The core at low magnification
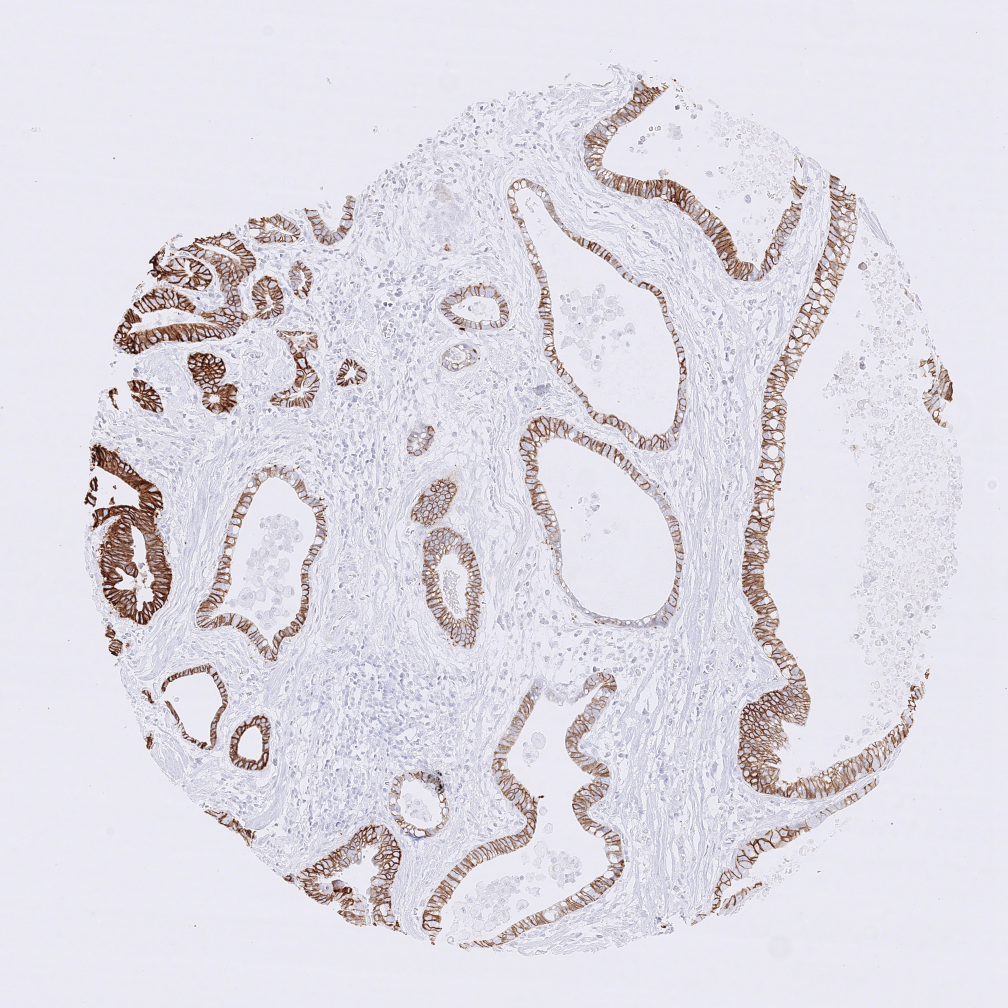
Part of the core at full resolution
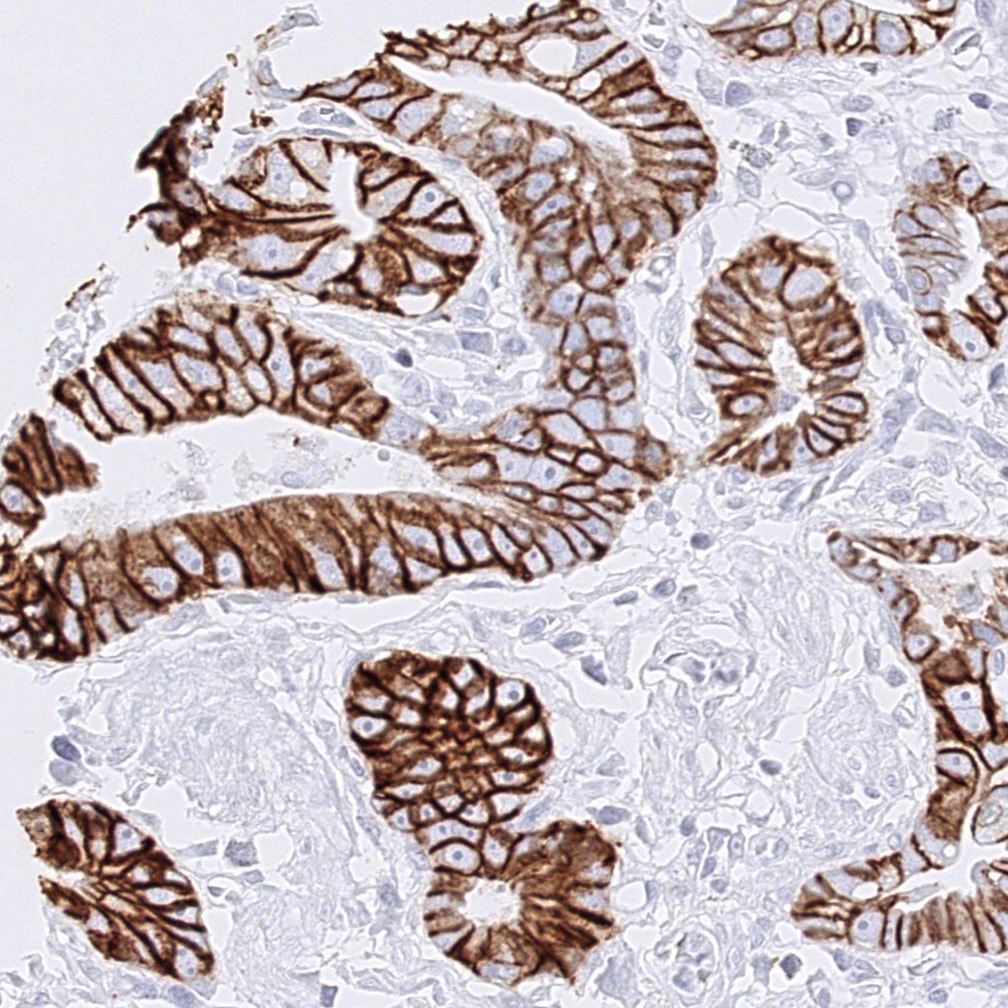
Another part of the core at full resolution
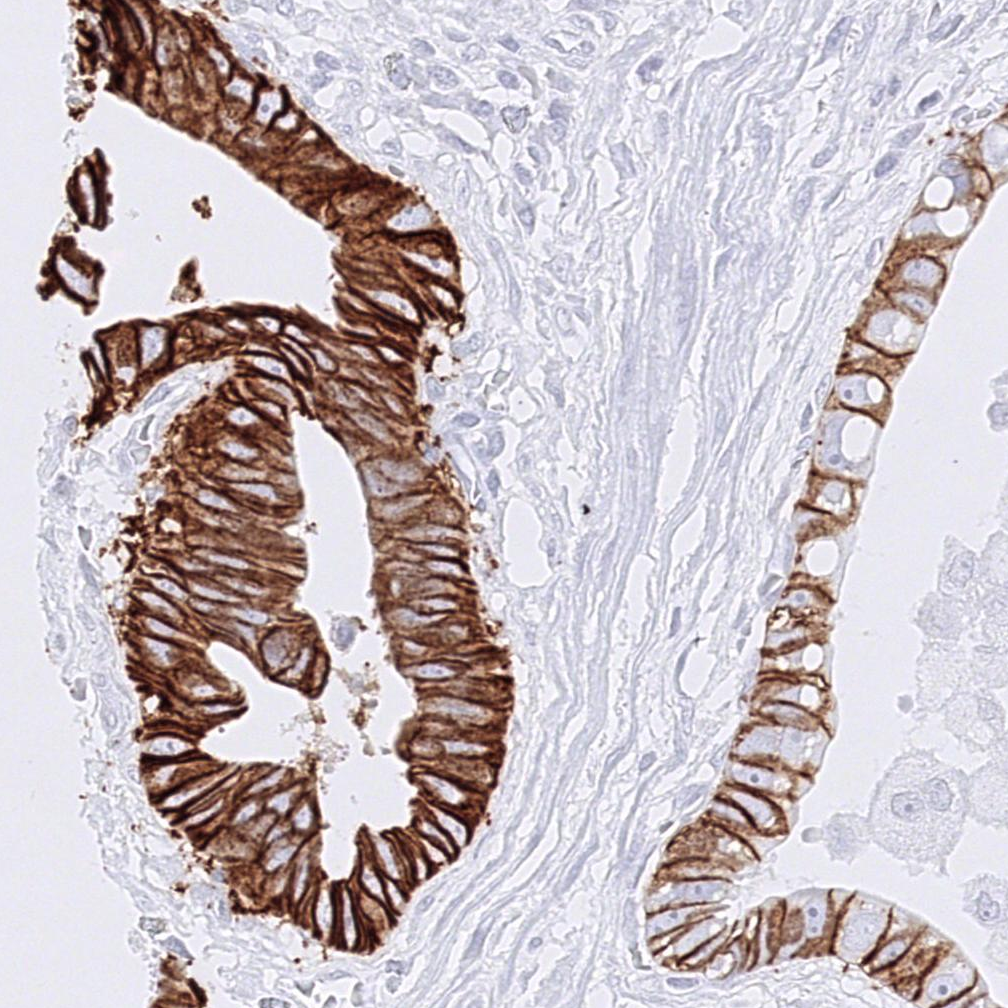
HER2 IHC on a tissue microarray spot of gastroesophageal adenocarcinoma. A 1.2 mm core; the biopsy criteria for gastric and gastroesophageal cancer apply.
HER2 IHC score: 3+
Interpretation: positive